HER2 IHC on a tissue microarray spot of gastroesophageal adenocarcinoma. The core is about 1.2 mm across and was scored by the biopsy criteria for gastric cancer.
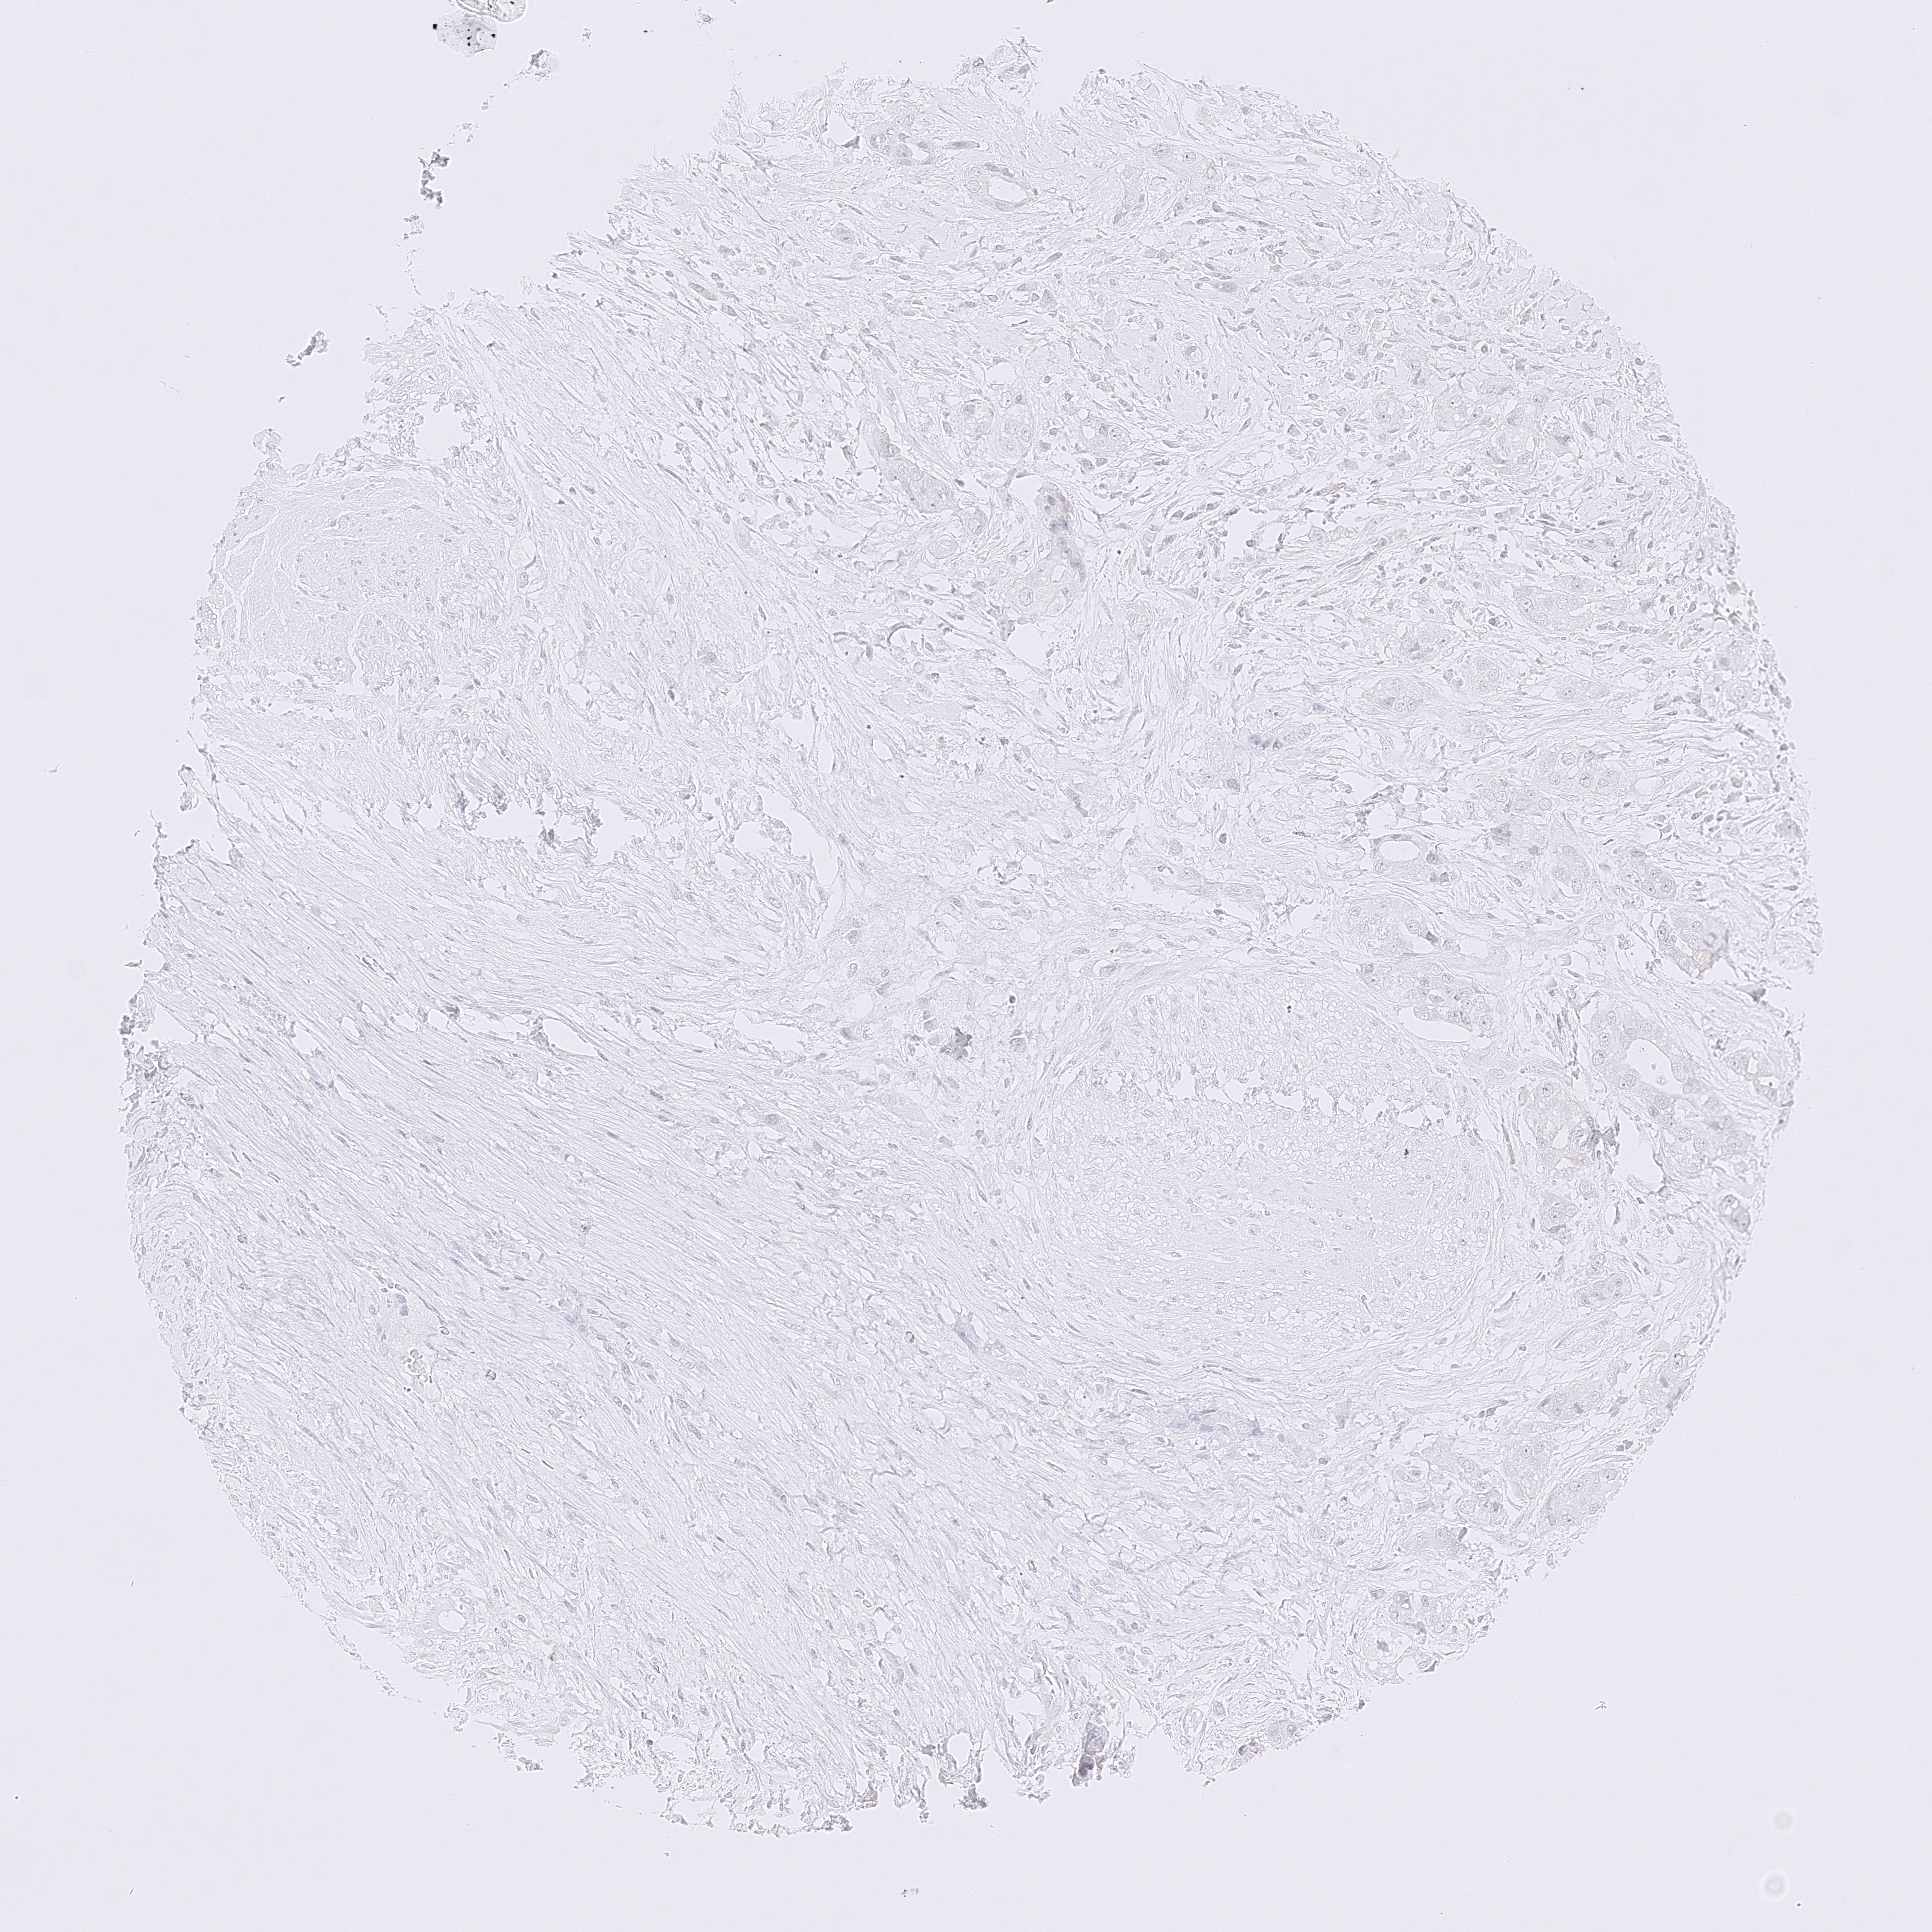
Score 0, which is negative.